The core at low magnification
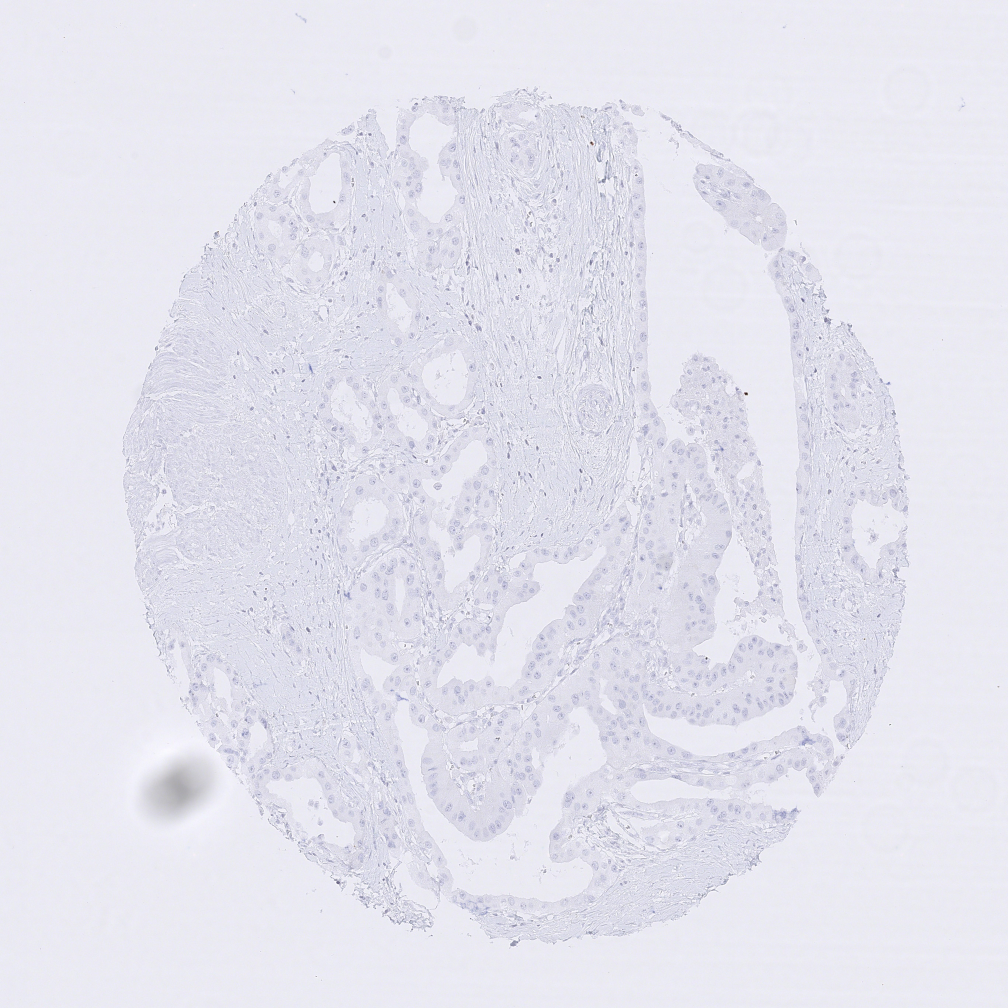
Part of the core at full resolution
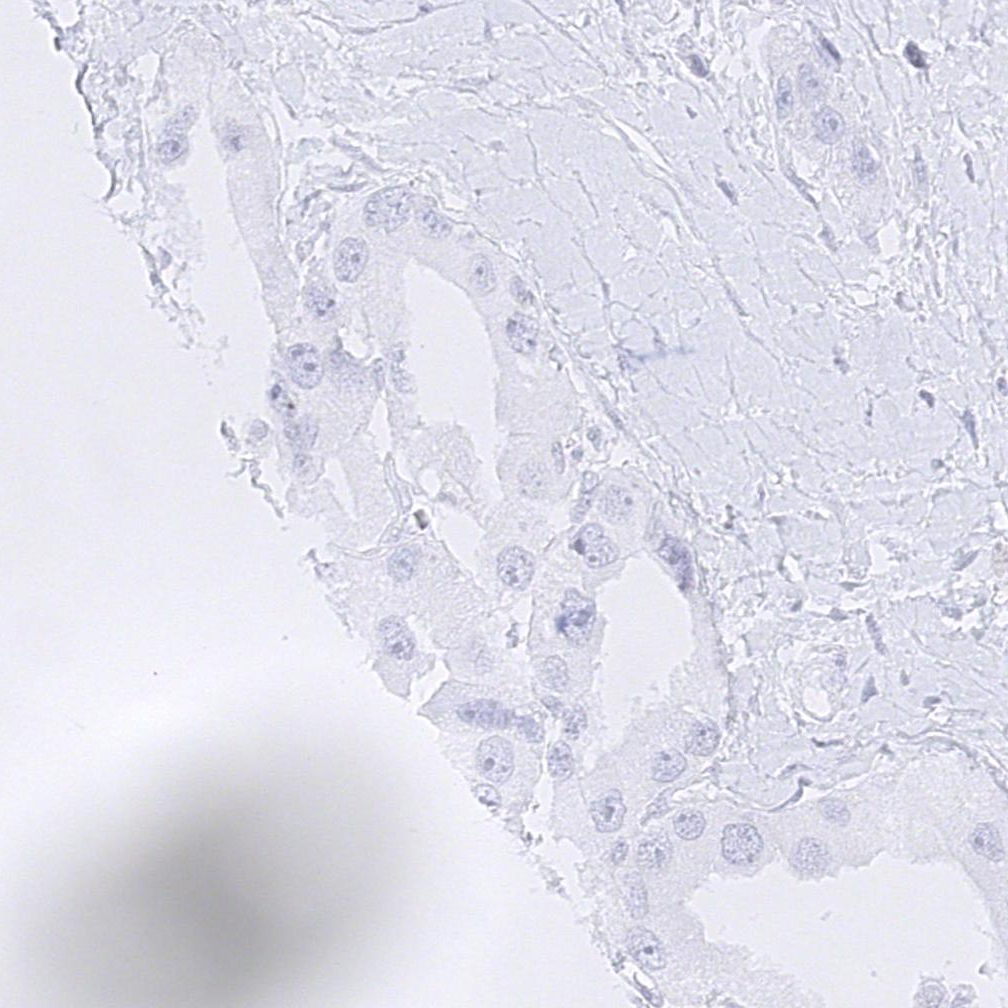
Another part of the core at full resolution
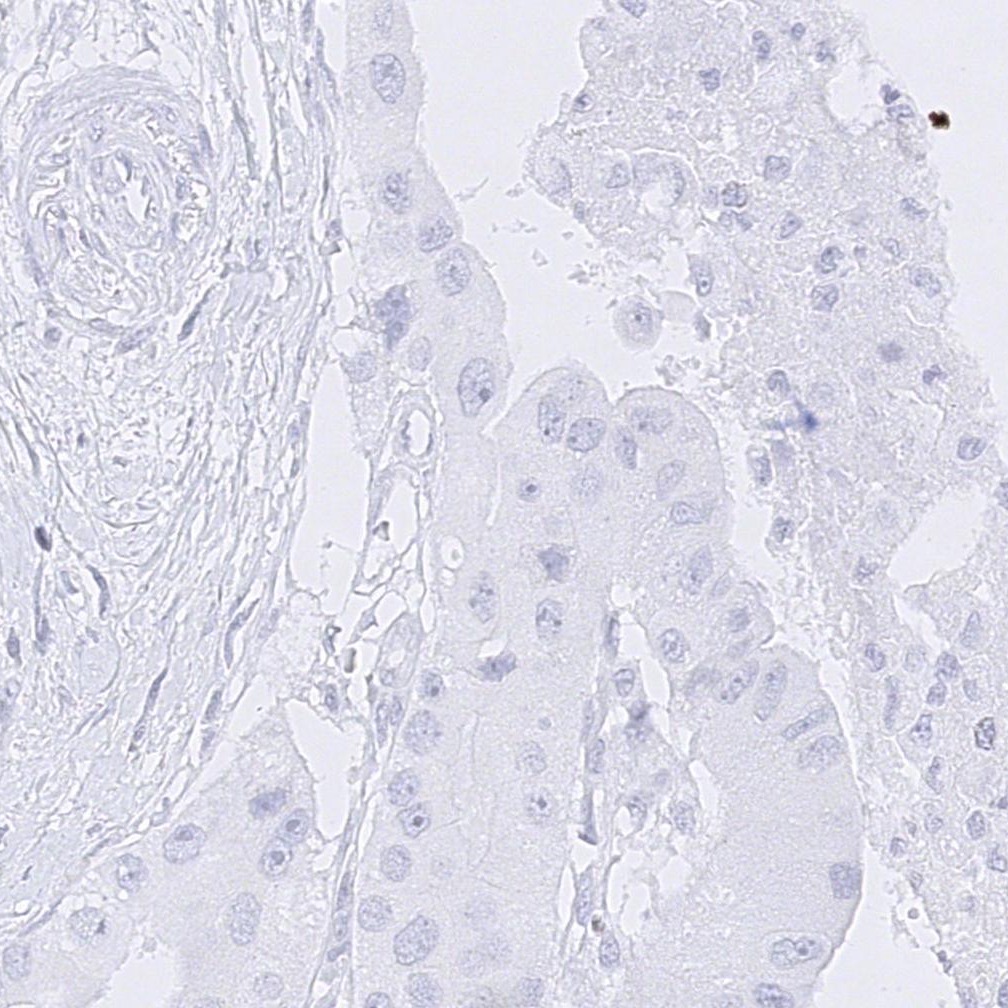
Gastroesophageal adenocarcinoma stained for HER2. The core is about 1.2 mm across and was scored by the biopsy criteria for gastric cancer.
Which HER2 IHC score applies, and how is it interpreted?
IHC score 0, negative.